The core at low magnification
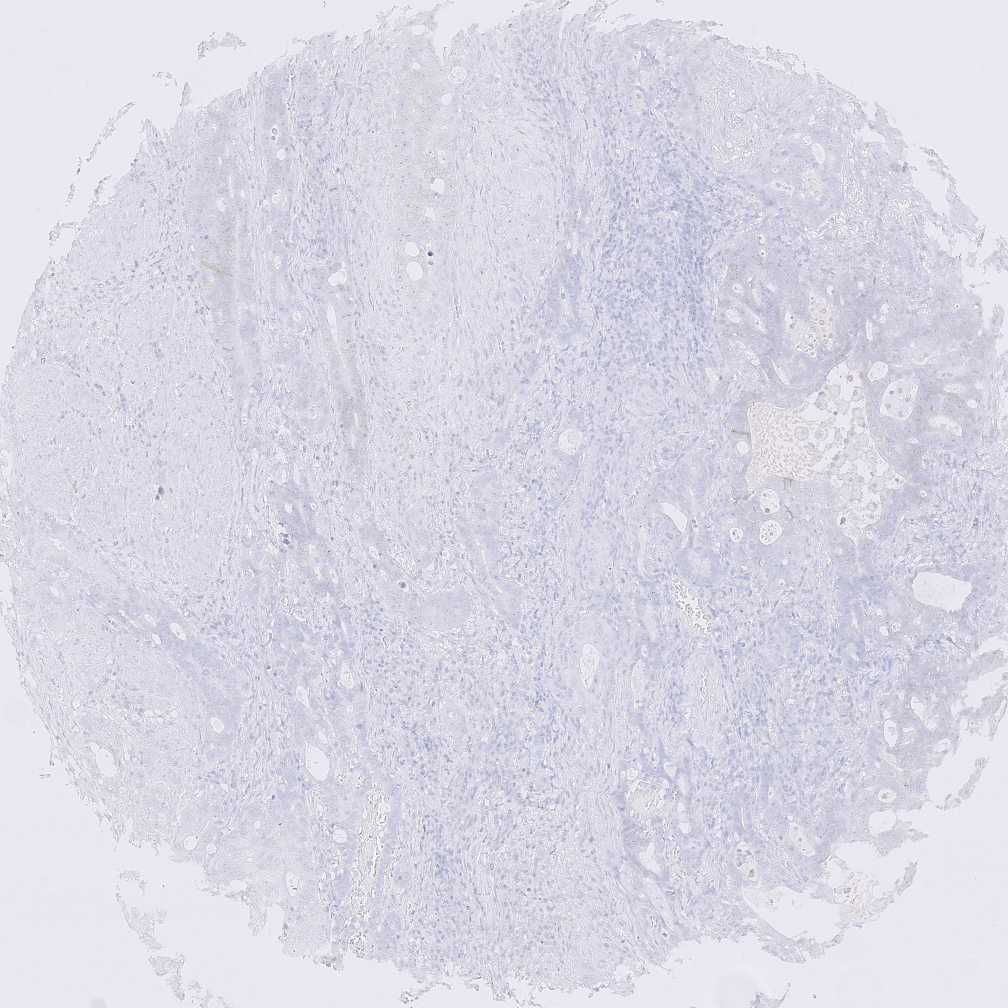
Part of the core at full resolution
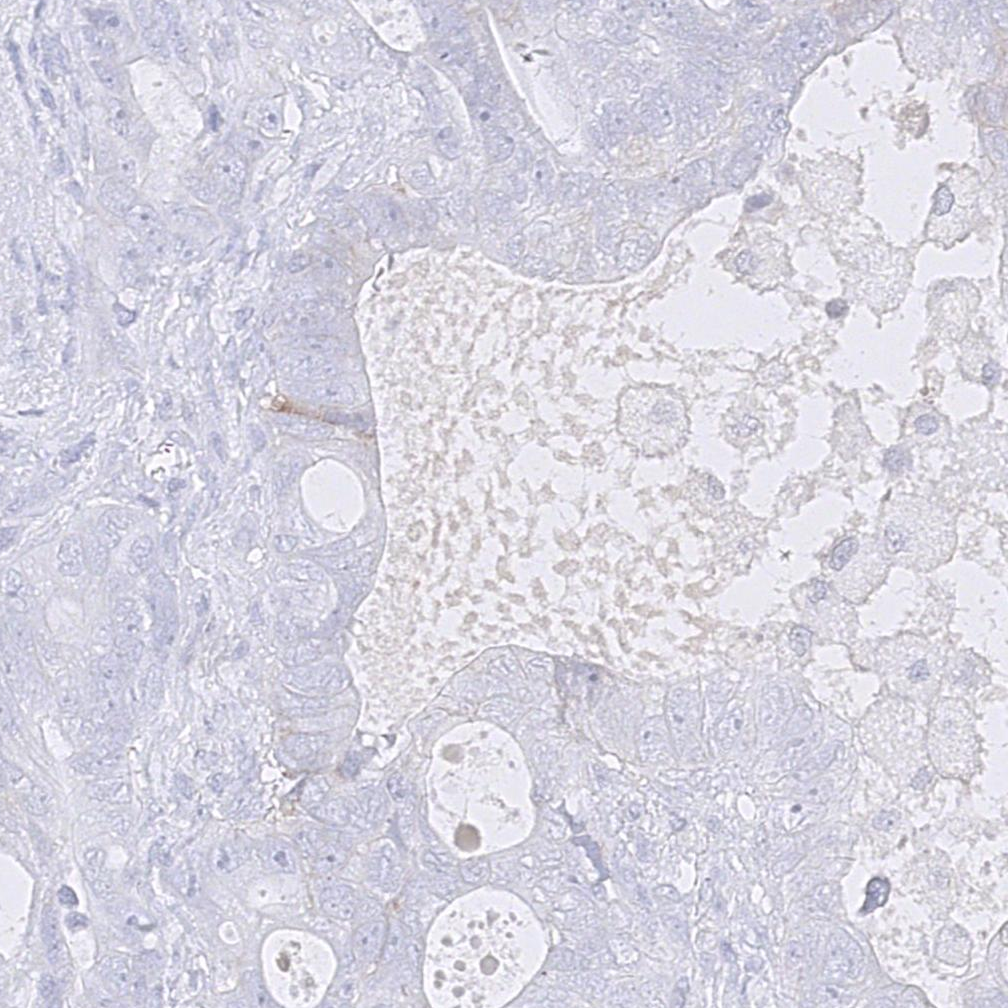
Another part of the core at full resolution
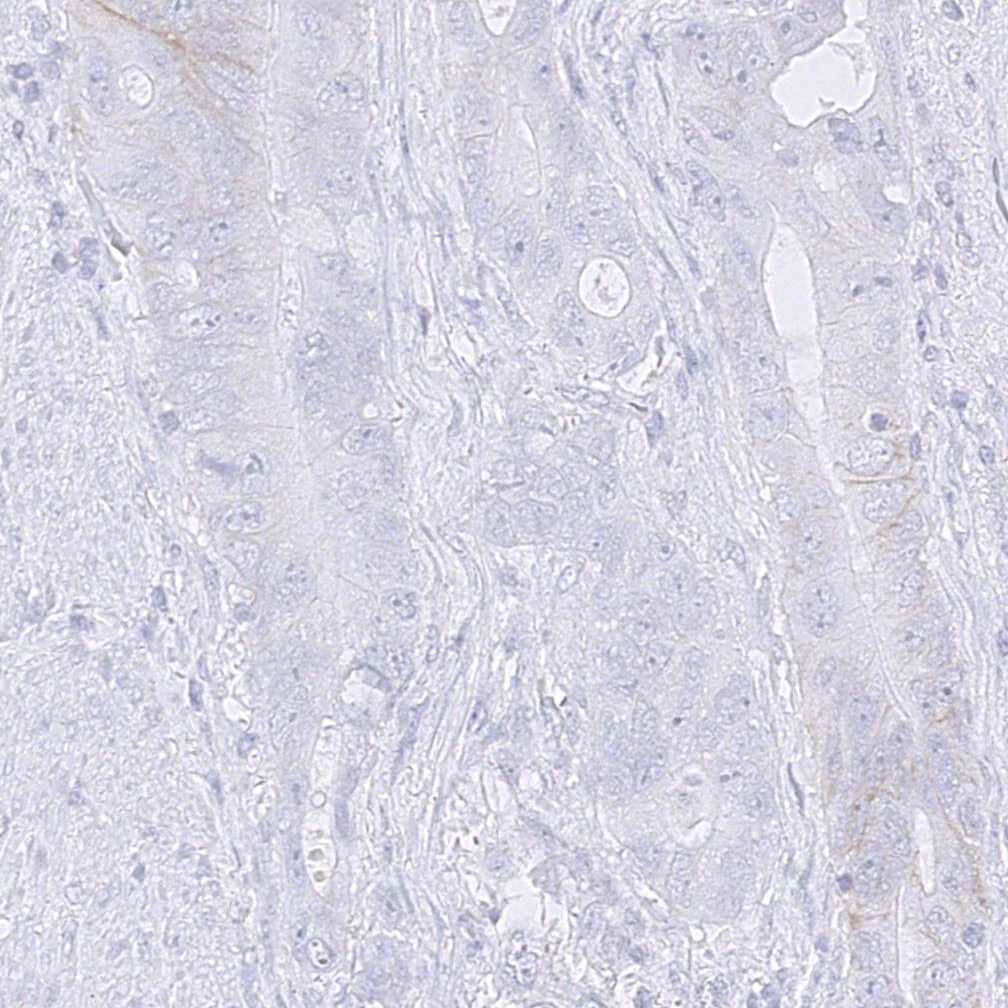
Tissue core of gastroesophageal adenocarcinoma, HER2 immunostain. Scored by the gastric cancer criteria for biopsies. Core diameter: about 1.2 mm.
HER2 IHC score: 0
Interpretation: negative